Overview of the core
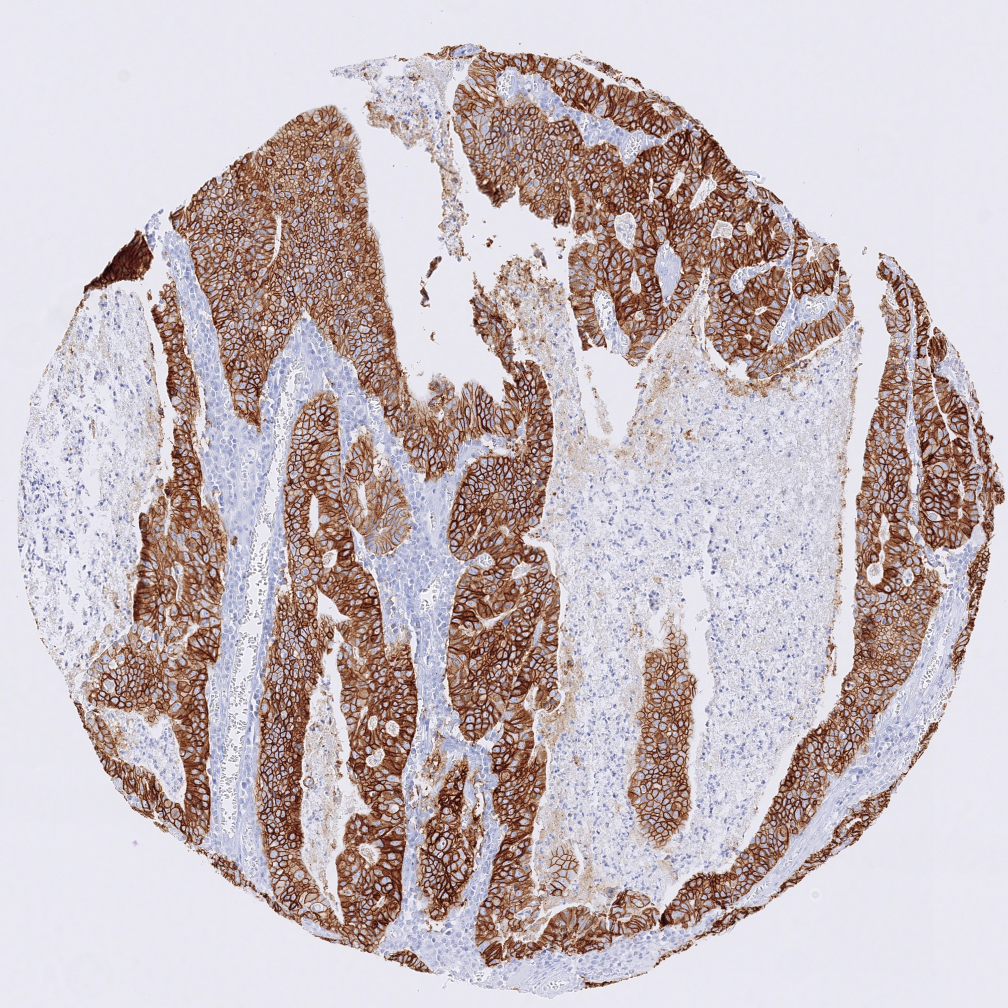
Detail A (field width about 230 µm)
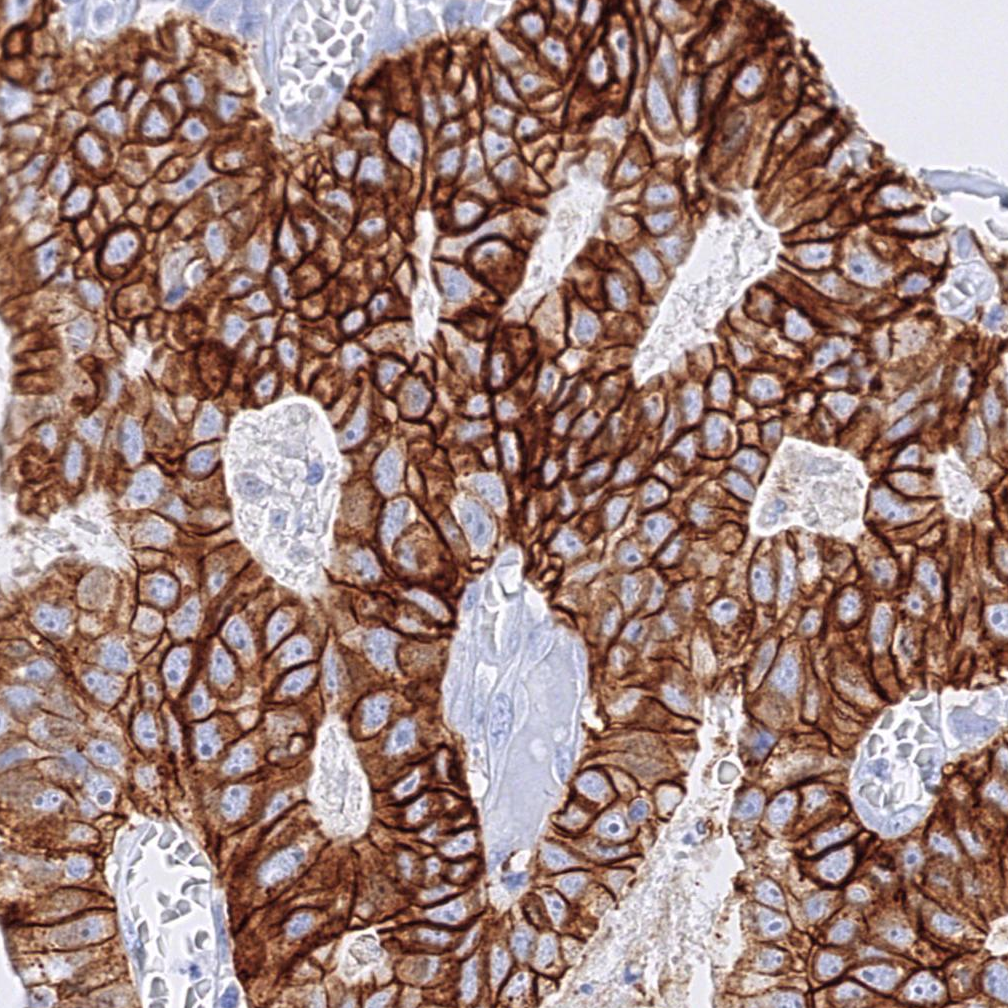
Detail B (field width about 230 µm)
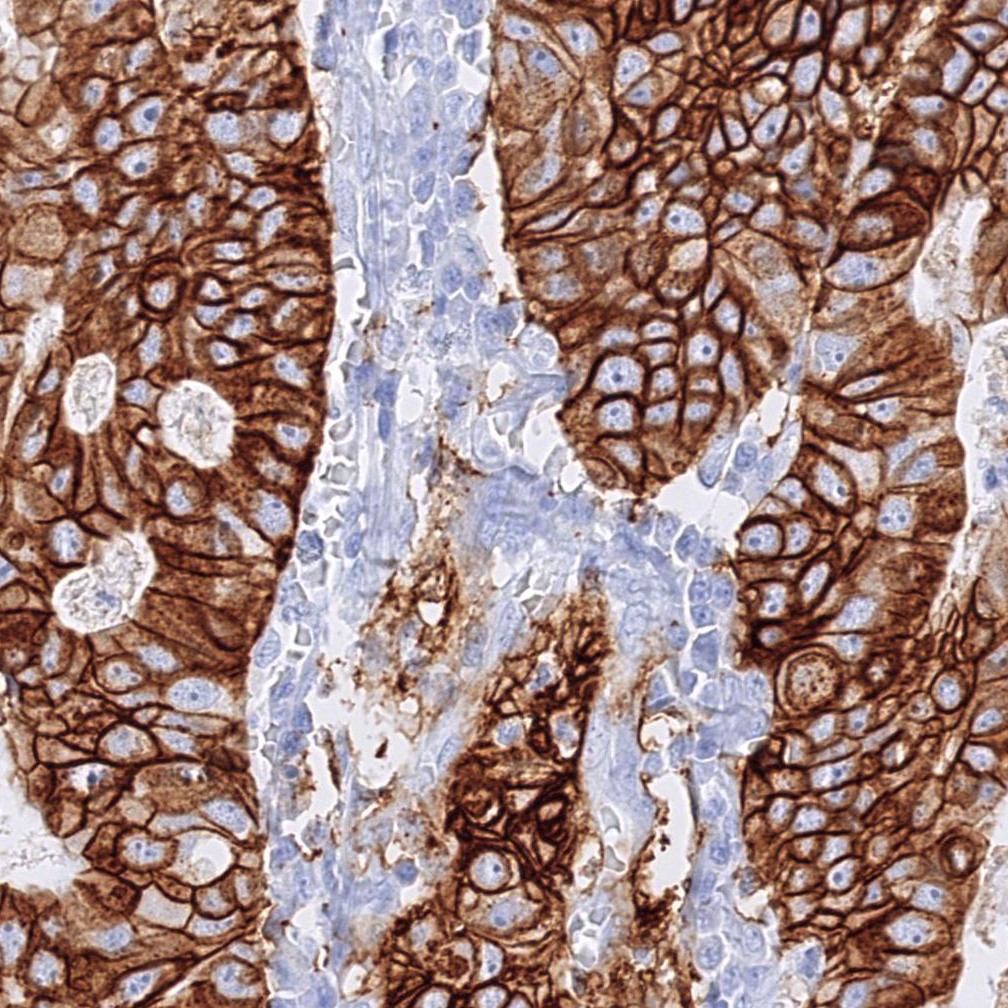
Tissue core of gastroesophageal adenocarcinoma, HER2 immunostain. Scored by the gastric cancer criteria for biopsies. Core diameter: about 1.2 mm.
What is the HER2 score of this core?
HER2 score 3+, positive.